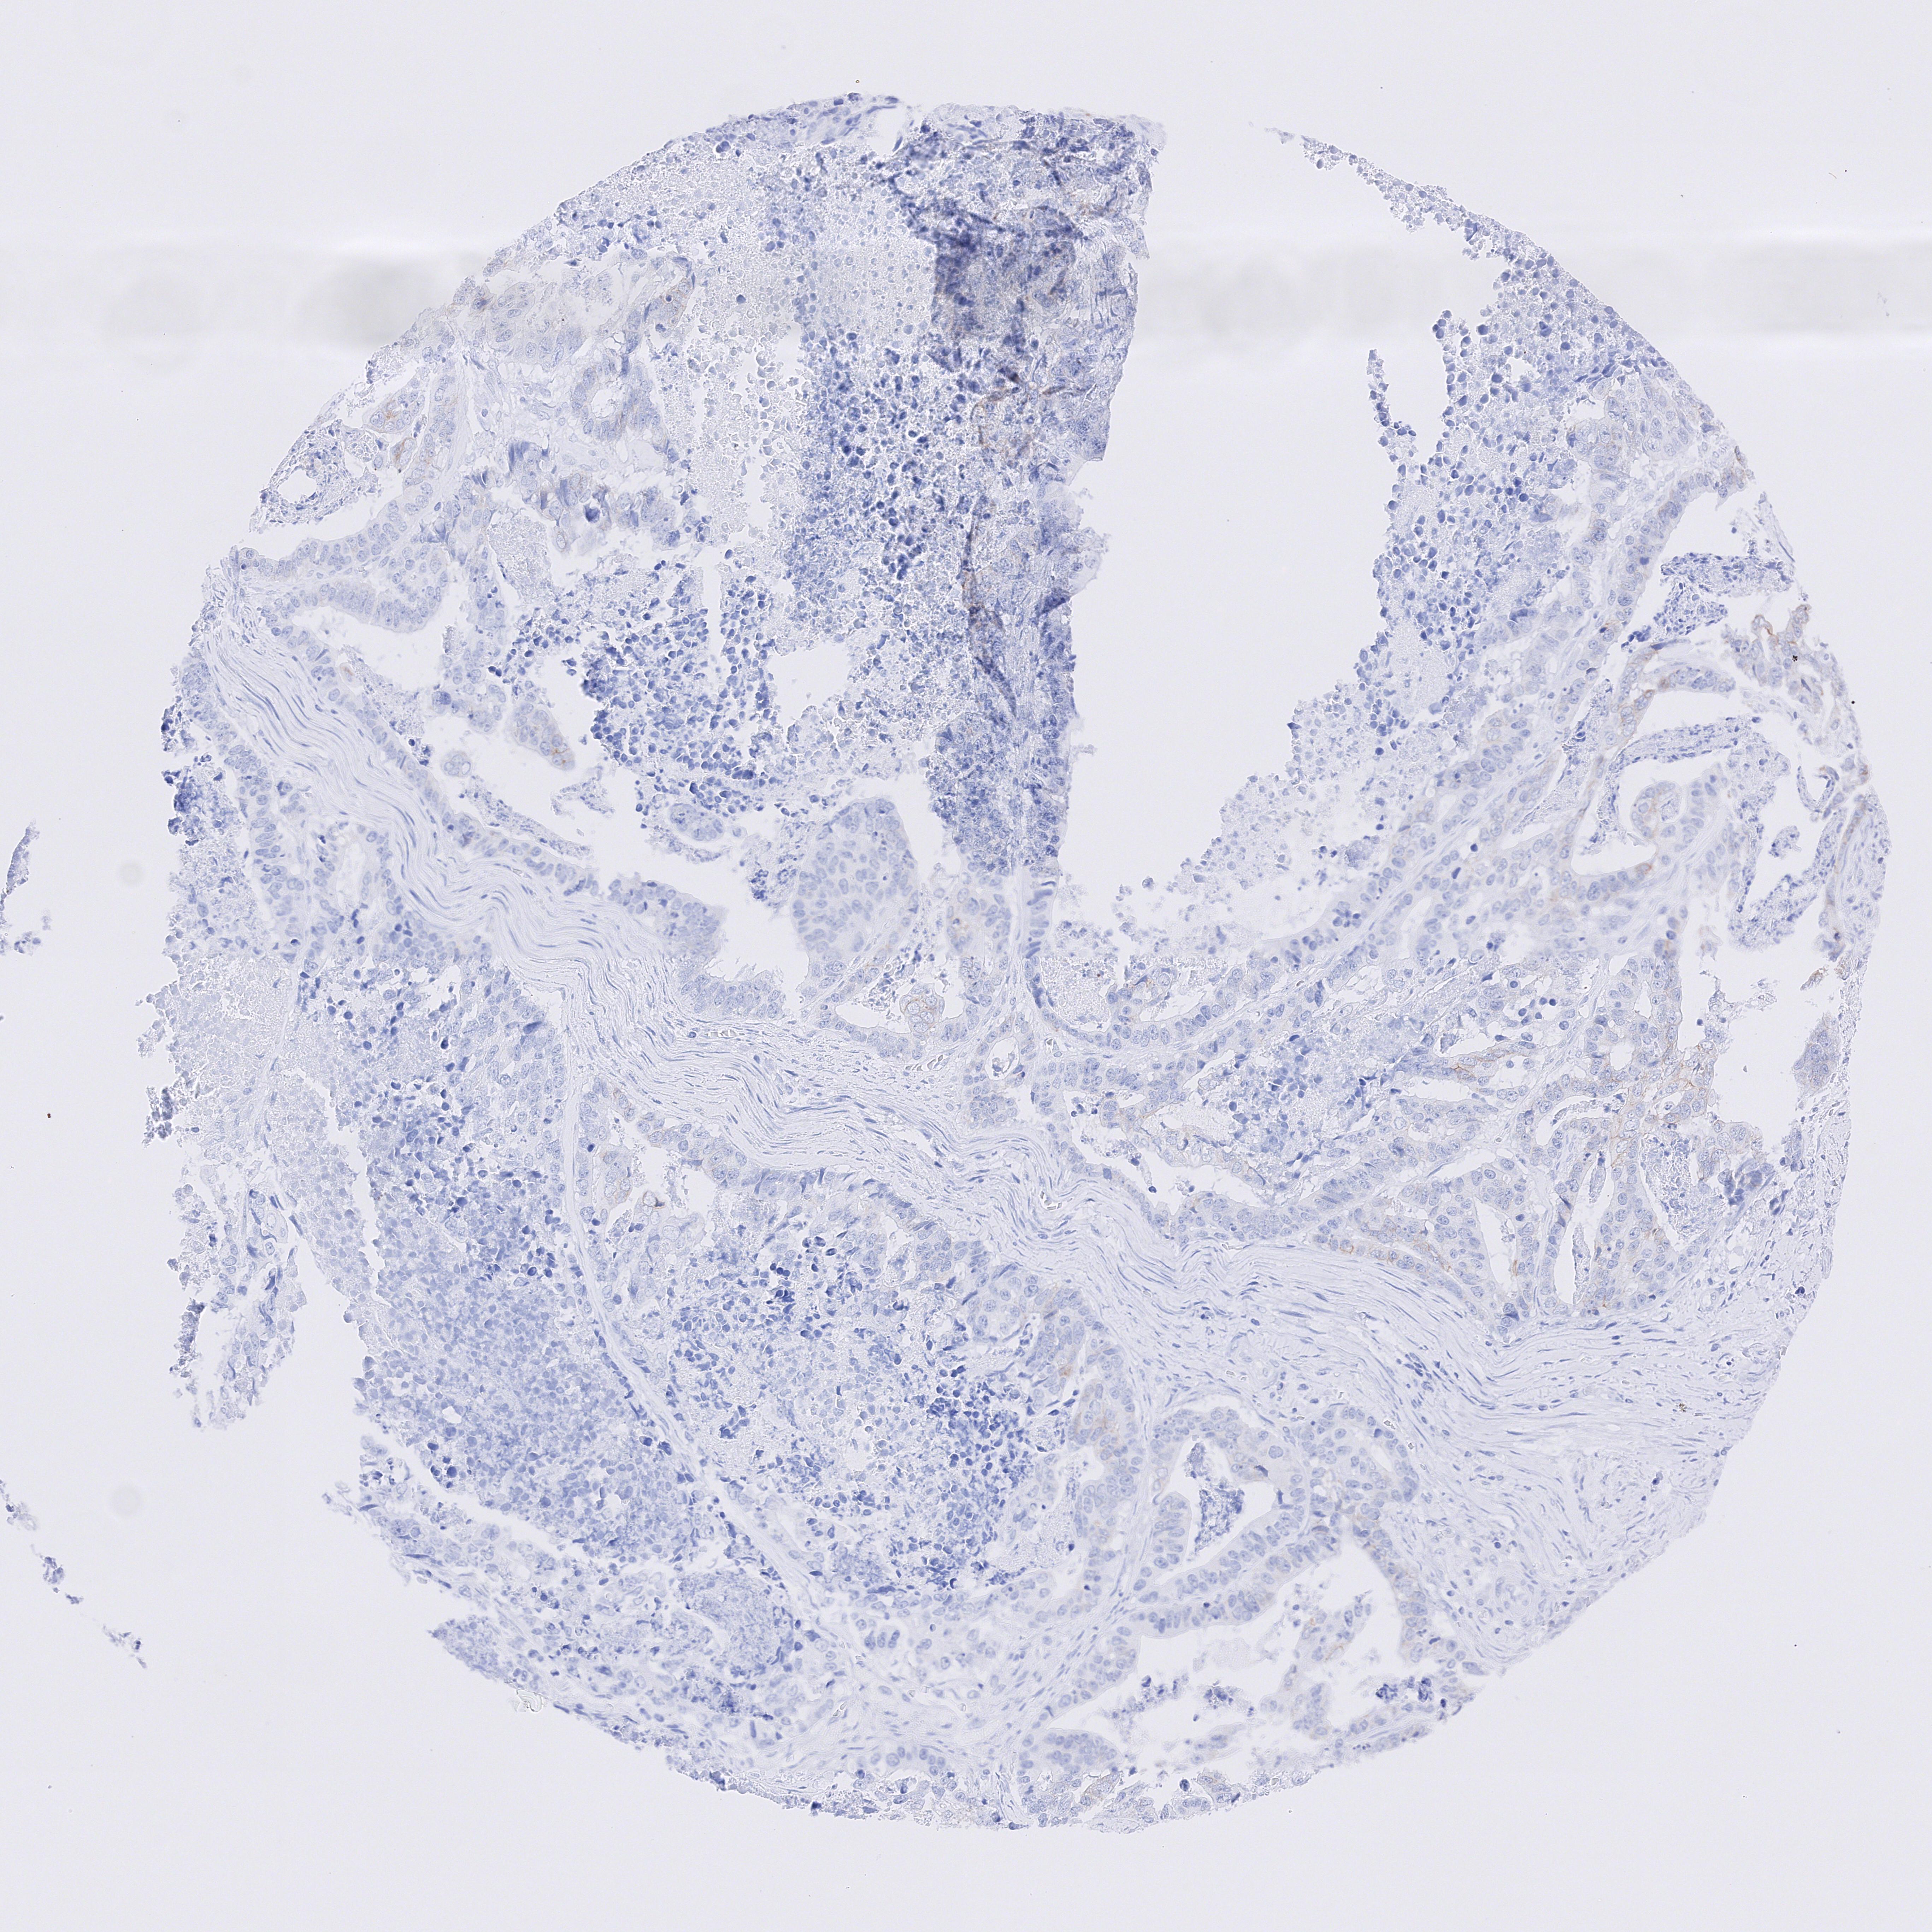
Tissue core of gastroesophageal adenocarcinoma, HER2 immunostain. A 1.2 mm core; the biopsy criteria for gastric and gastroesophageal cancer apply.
{"her2_ihc_score": "1+", "interpretation": "negative"}